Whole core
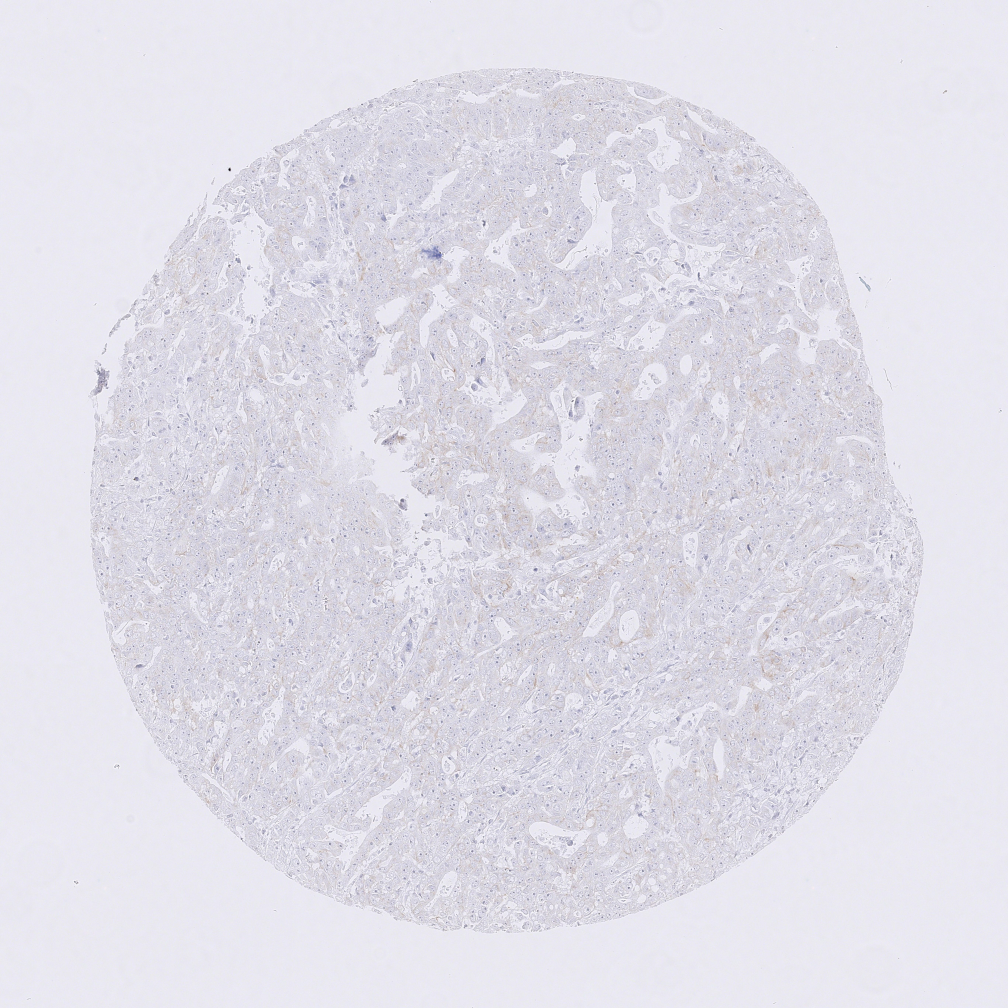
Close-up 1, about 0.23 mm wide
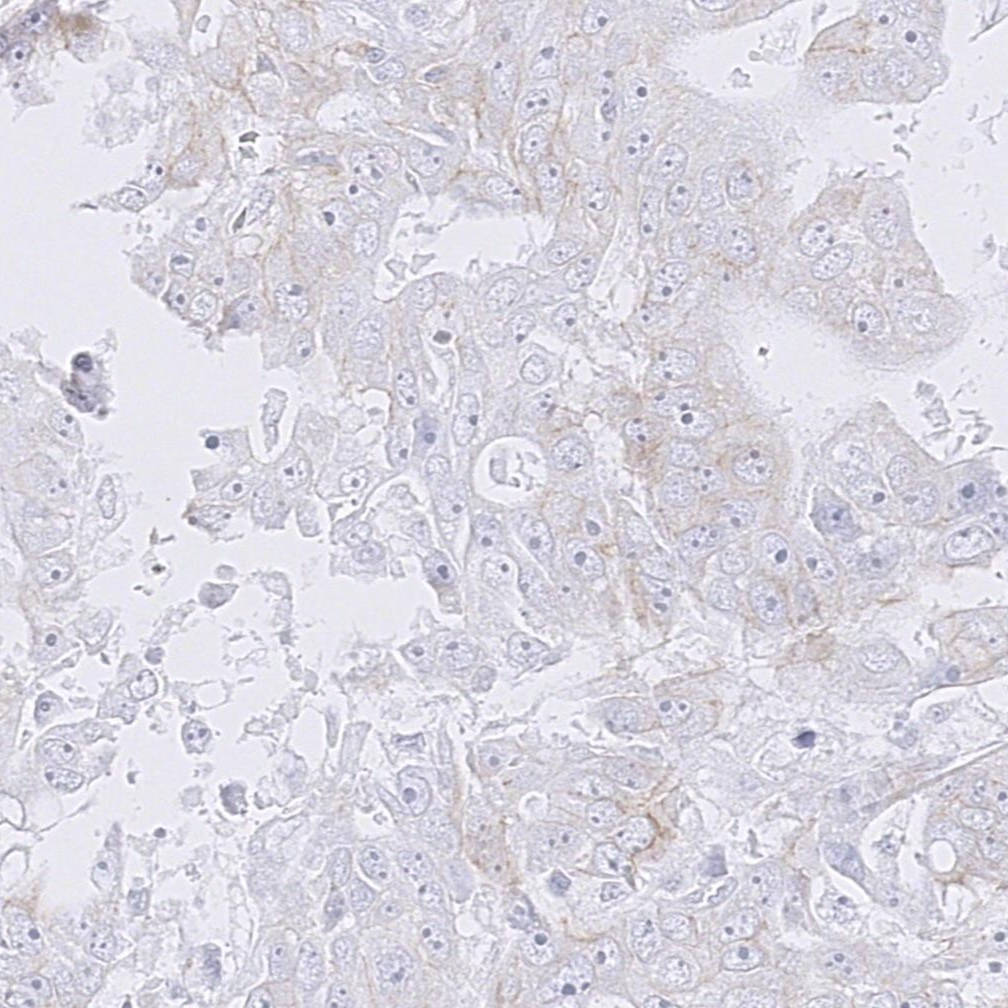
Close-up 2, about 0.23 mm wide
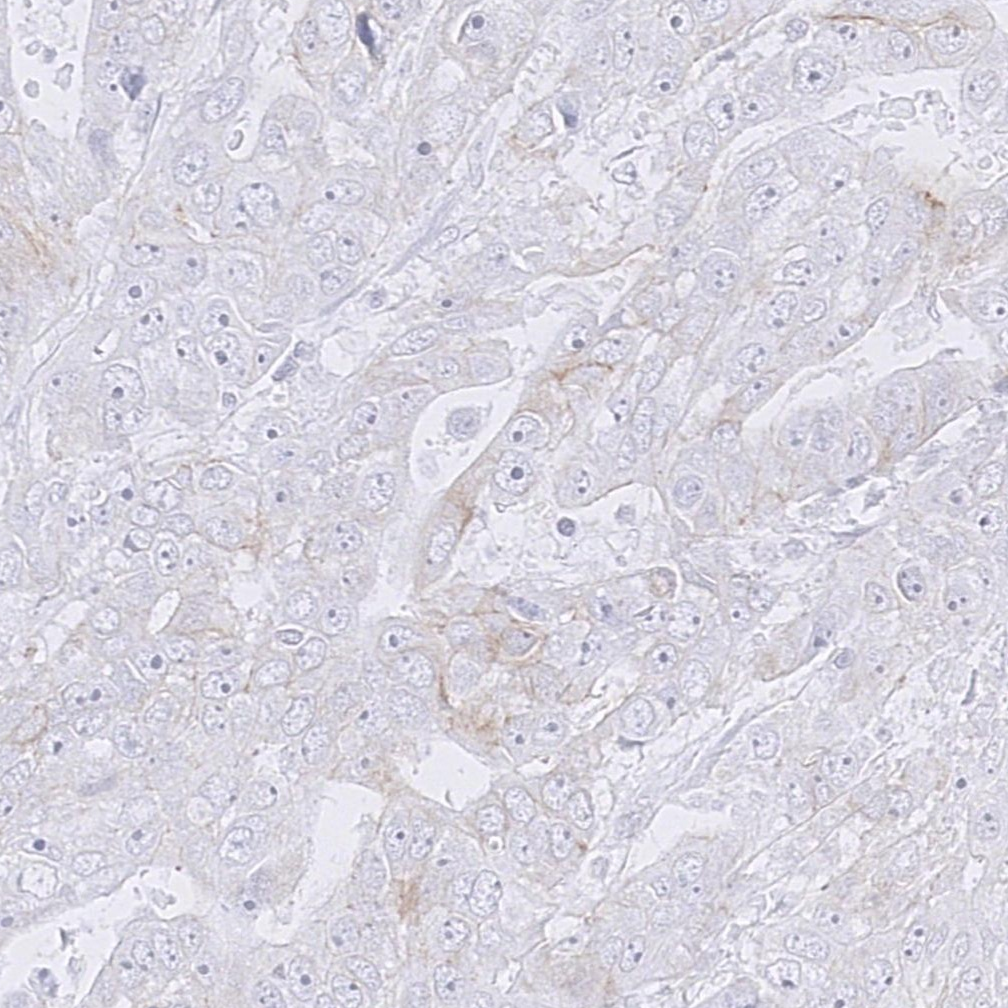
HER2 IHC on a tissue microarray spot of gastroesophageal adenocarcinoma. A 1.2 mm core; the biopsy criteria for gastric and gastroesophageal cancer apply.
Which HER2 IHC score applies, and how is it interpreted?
Score 0, which is negative.